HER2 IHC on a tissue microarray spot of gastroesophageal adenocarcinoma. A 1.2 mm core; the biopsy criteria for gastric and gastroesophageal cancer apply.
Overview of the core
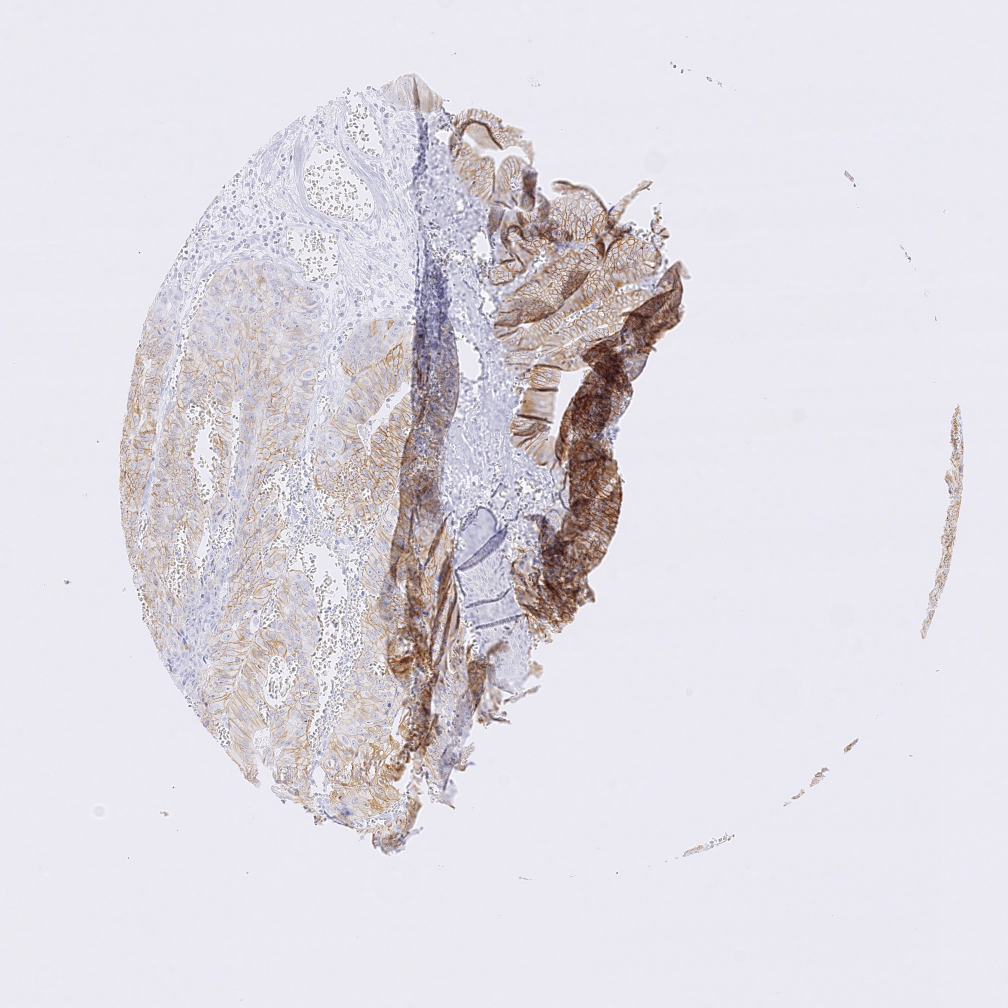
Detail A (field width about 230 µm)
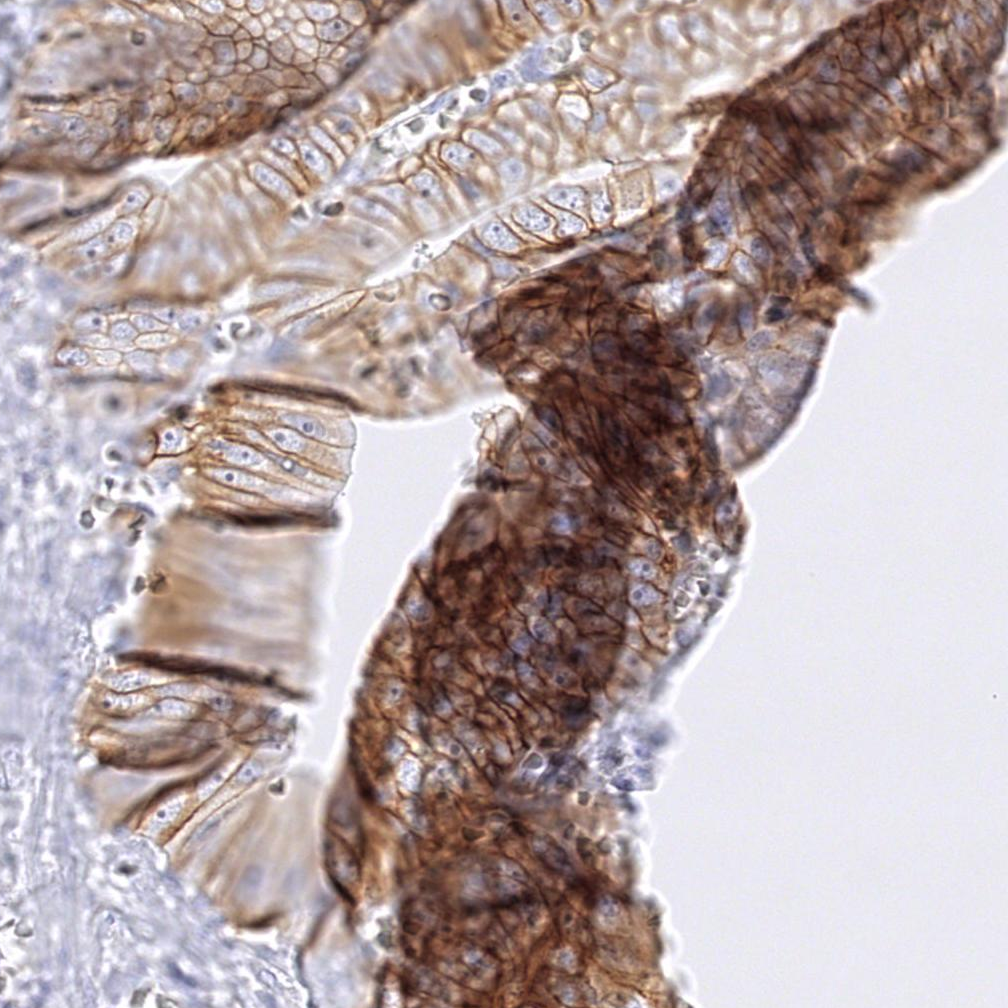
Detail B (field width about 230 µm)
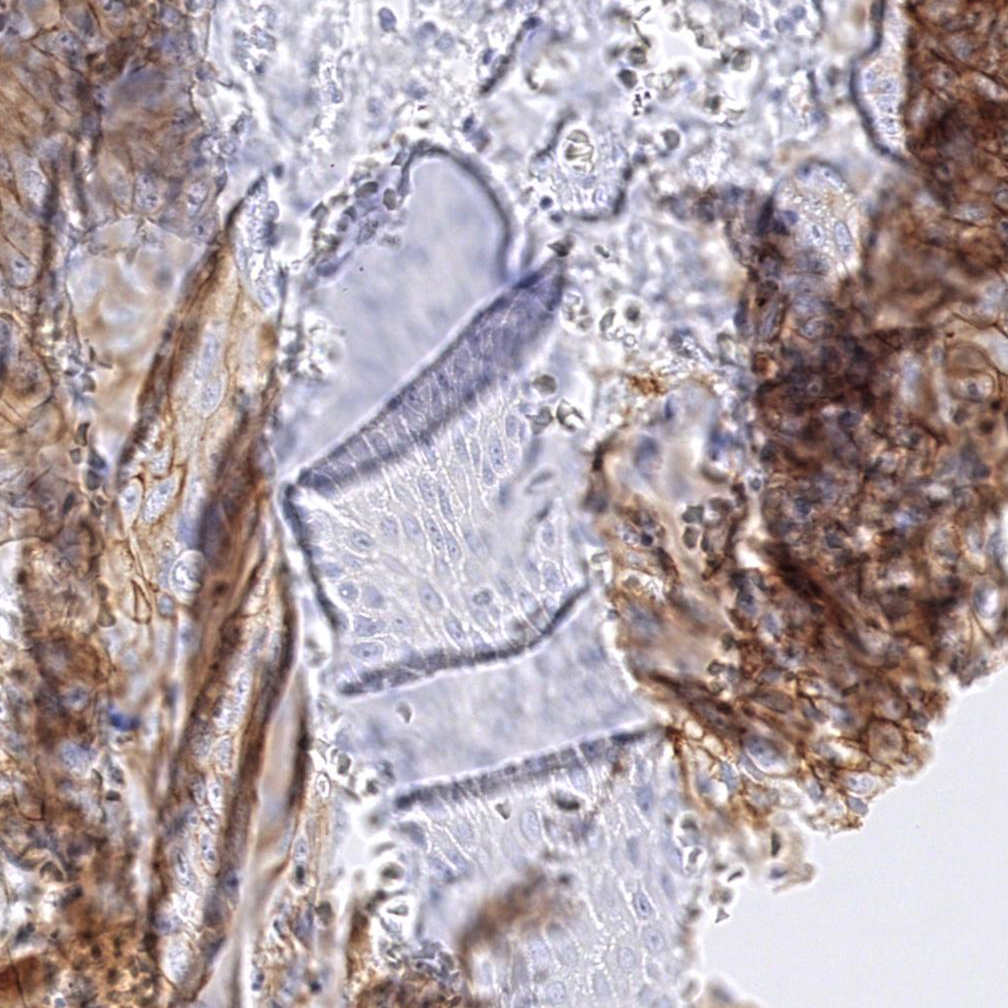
HER2 score: 2+
Interpretation: equivocal. In situ hybridization is needed.
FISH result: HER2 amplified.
Final HER2 status: positive.